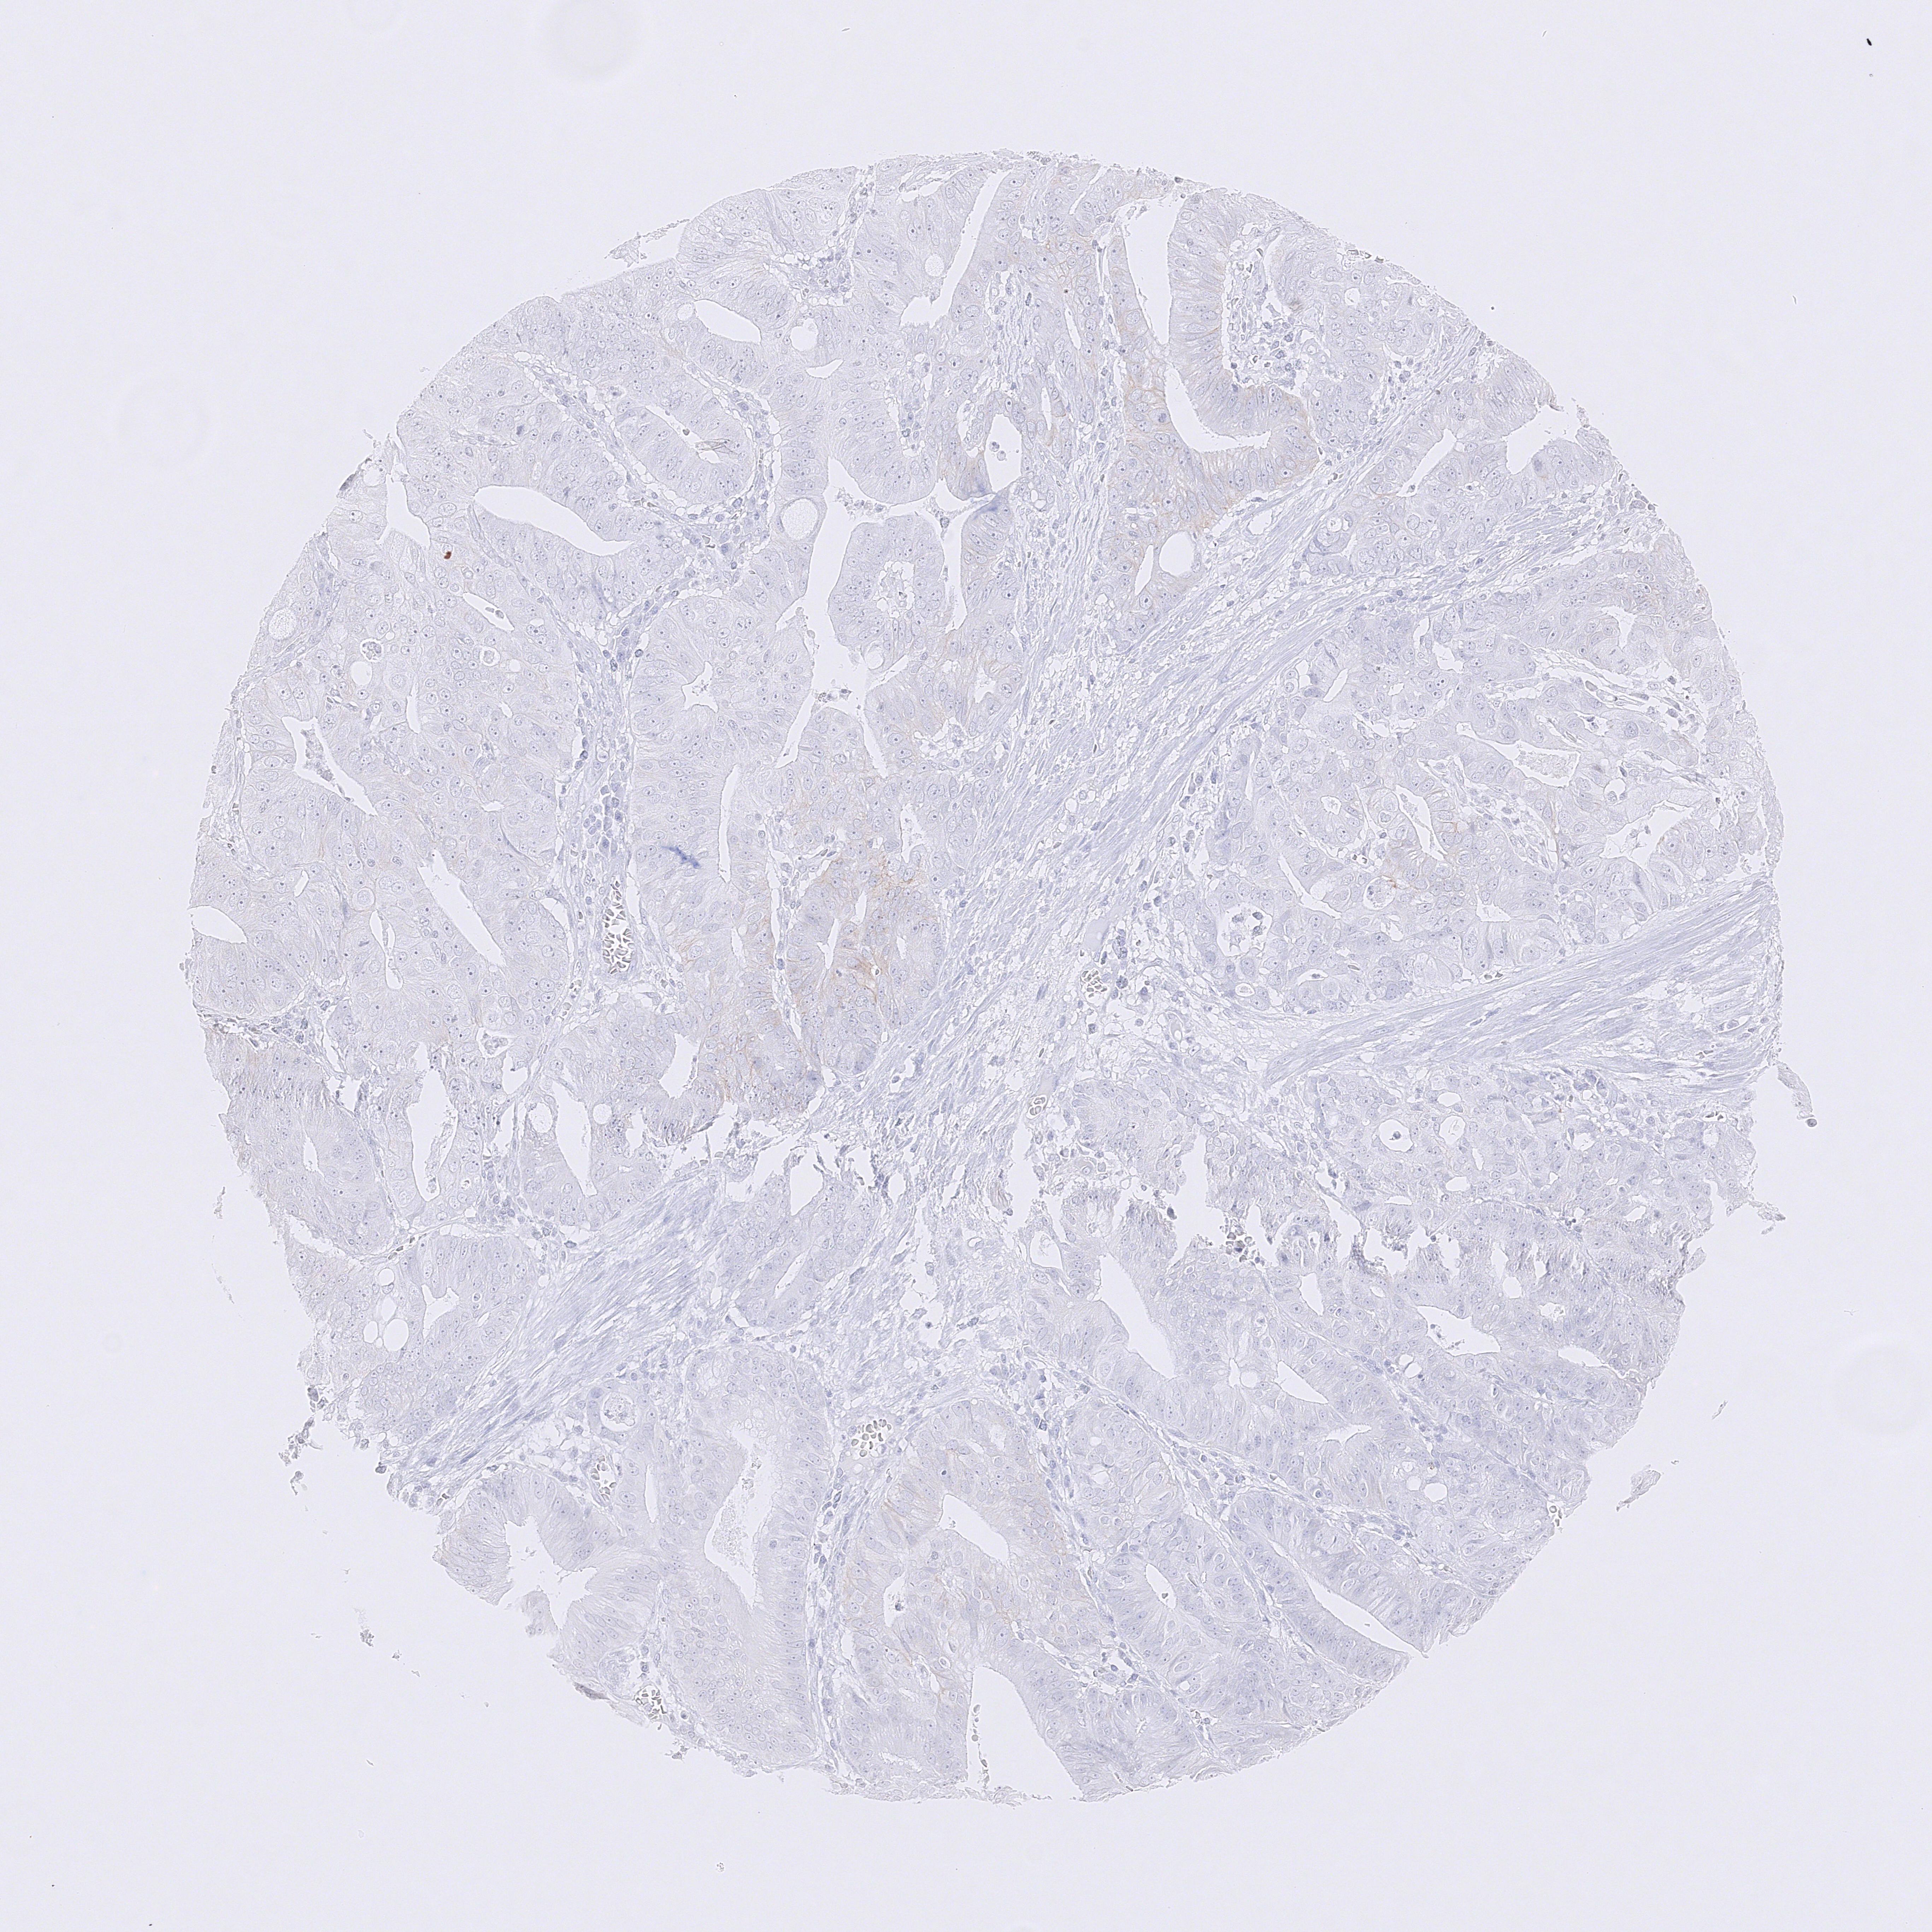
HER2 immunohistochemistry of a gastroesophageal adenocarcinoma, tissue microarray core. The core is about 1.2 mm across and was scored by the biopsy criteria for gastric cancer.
IHC score: 0
Interpretation: negative